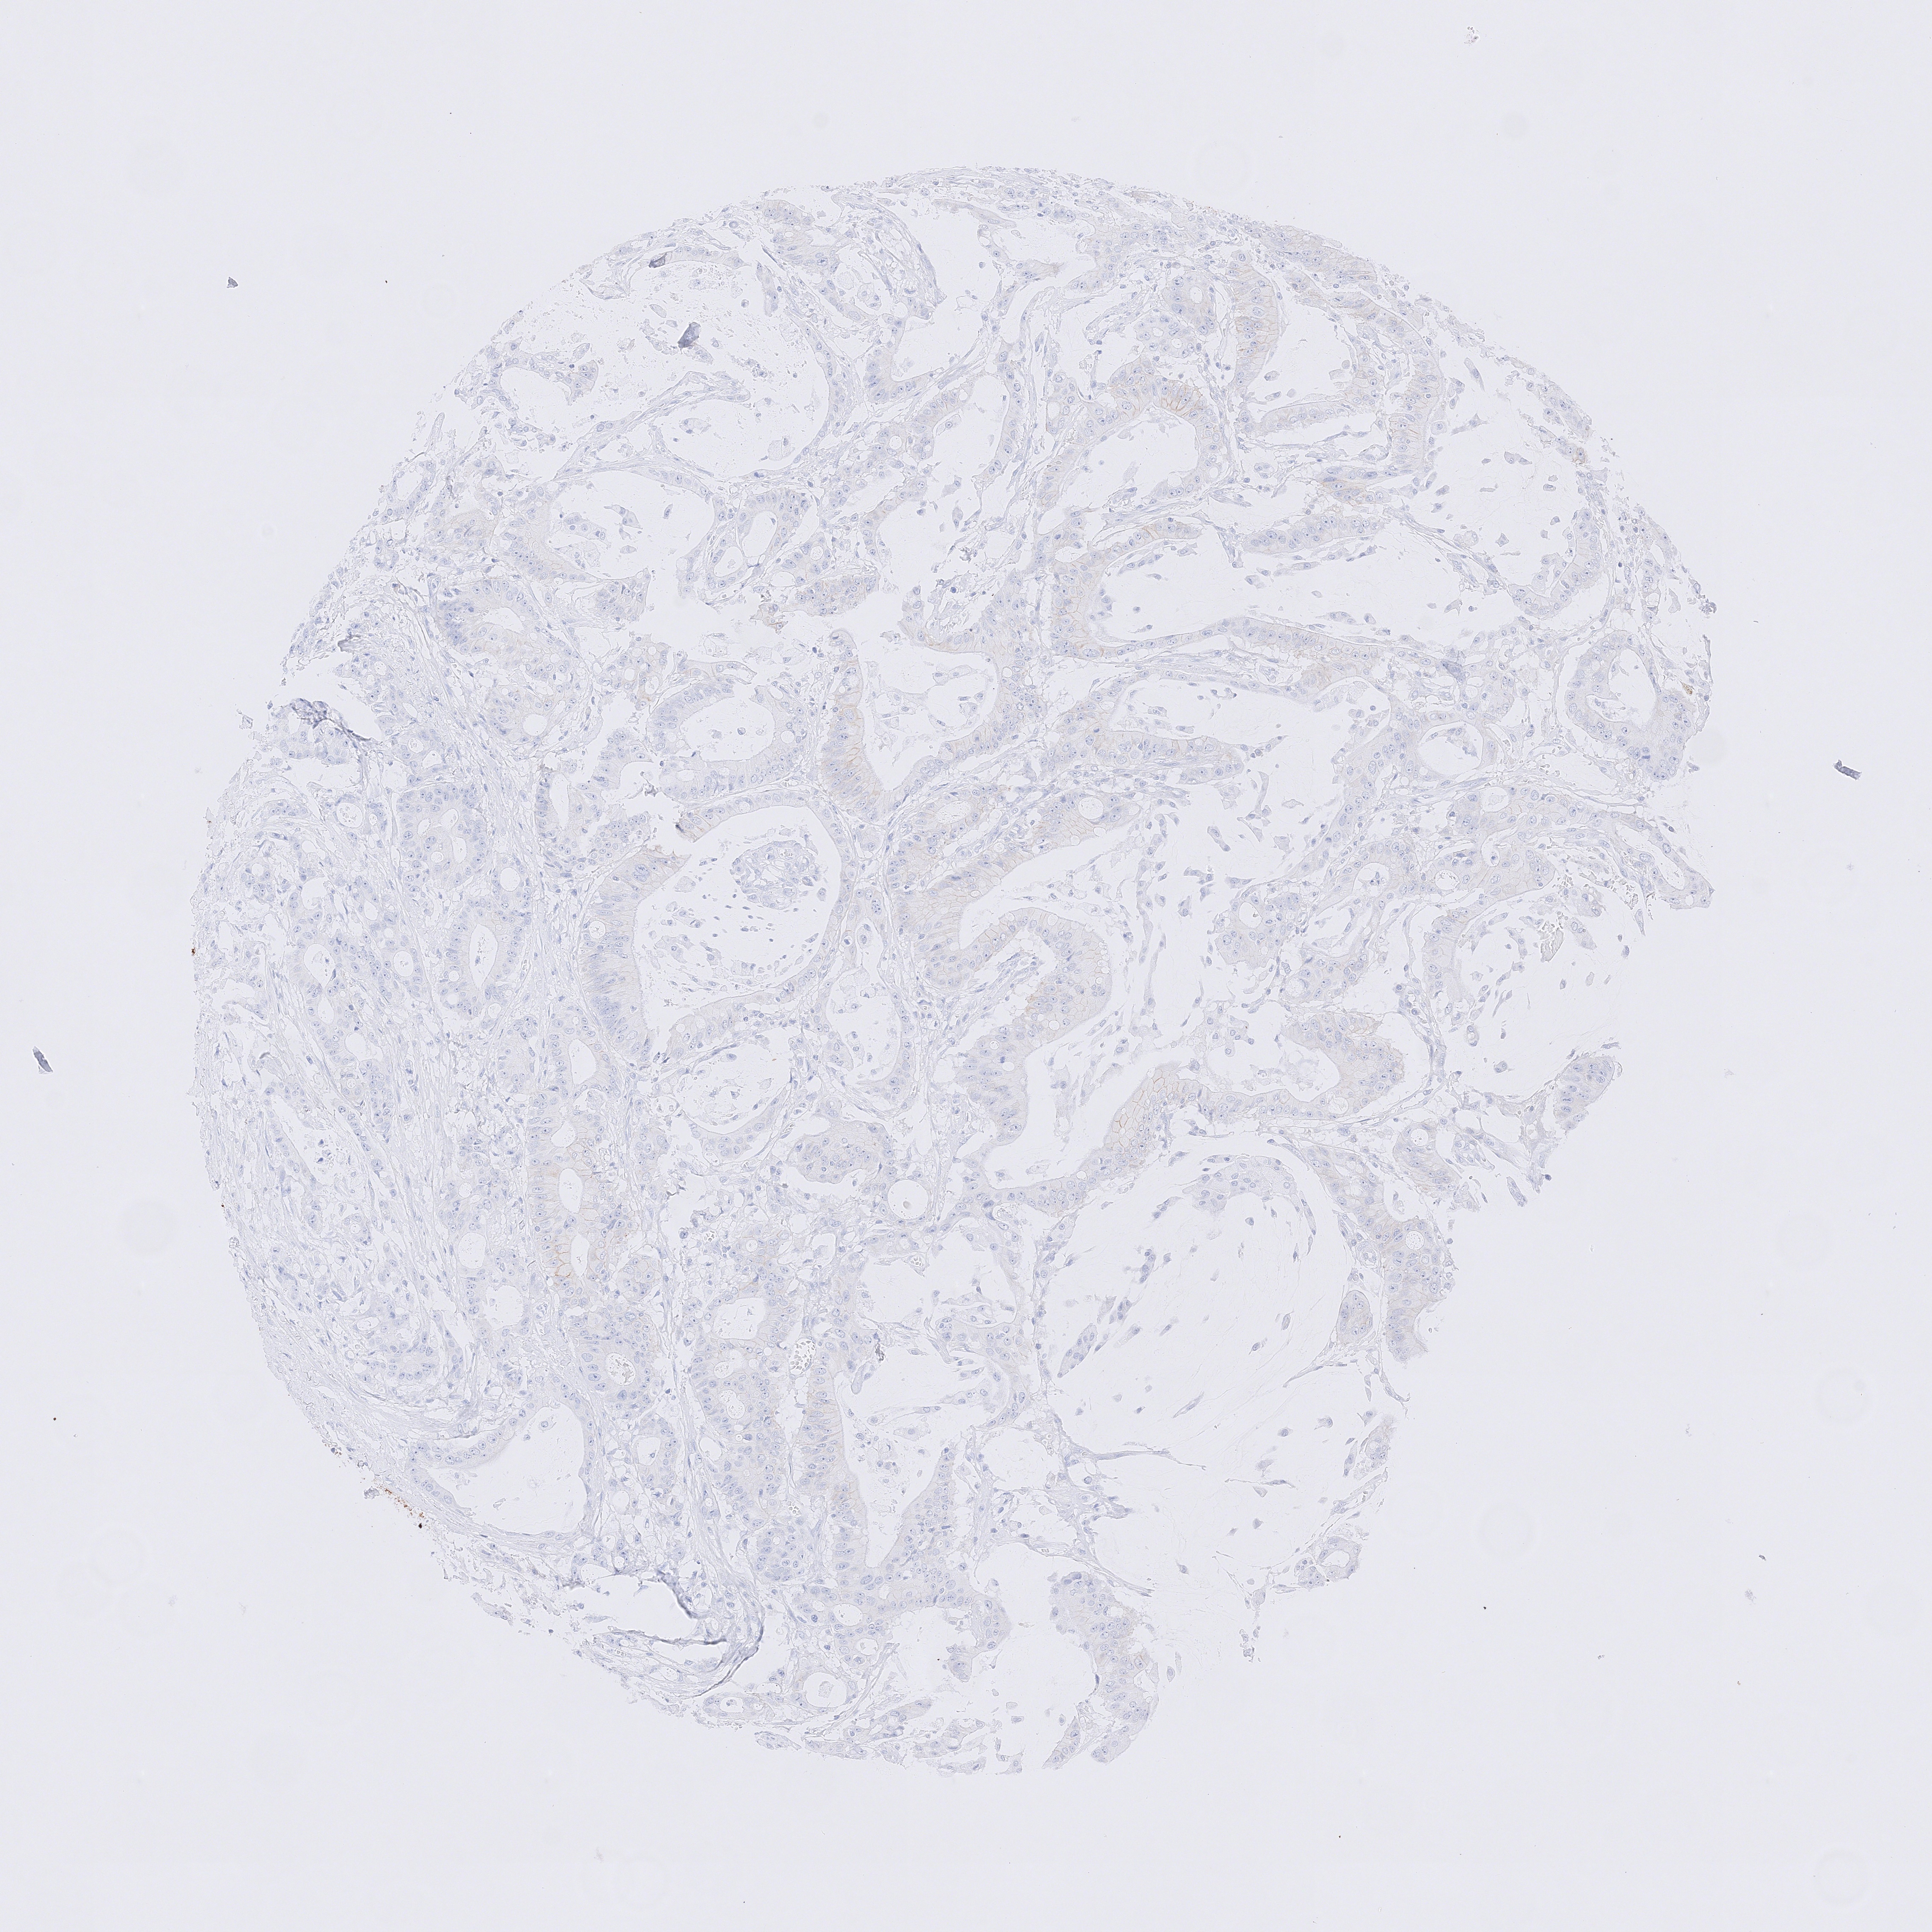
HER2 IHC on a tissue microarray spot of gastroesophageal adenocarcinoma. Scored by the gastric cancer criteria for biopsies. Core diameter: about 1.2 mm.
HER2 status: negative